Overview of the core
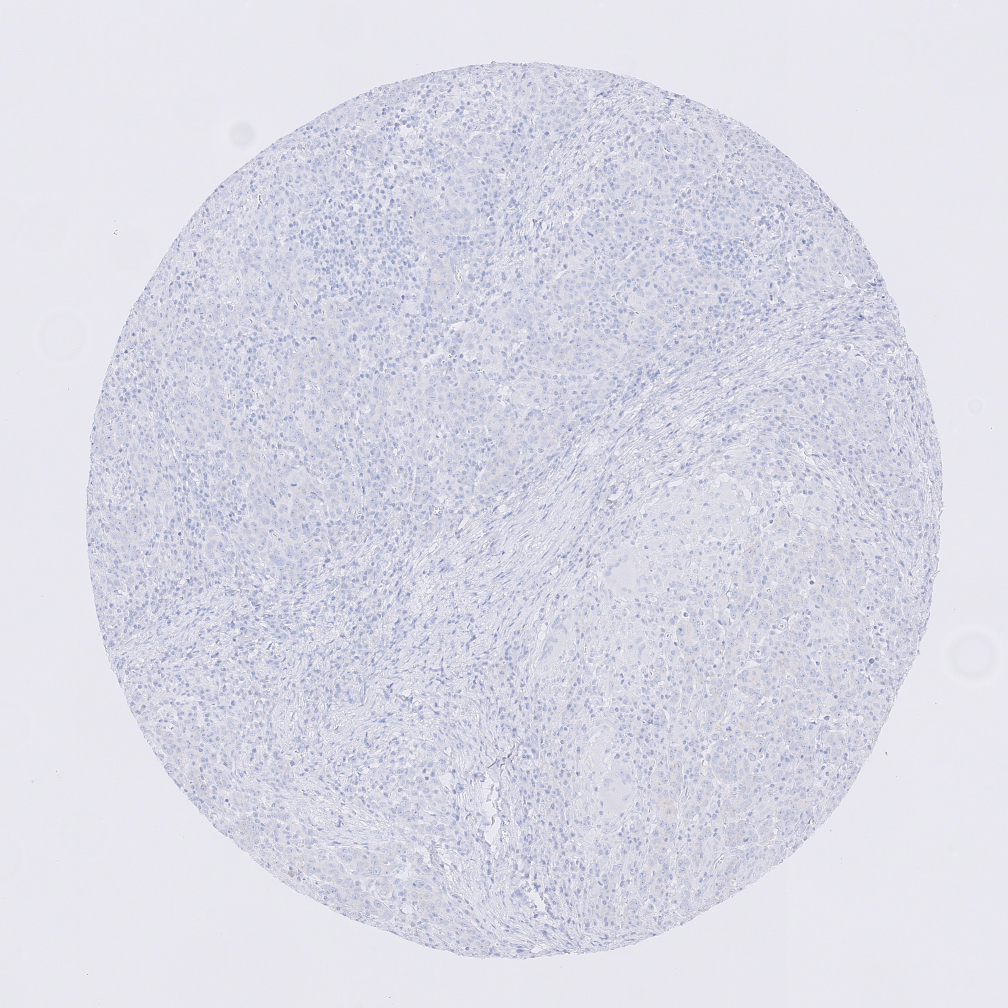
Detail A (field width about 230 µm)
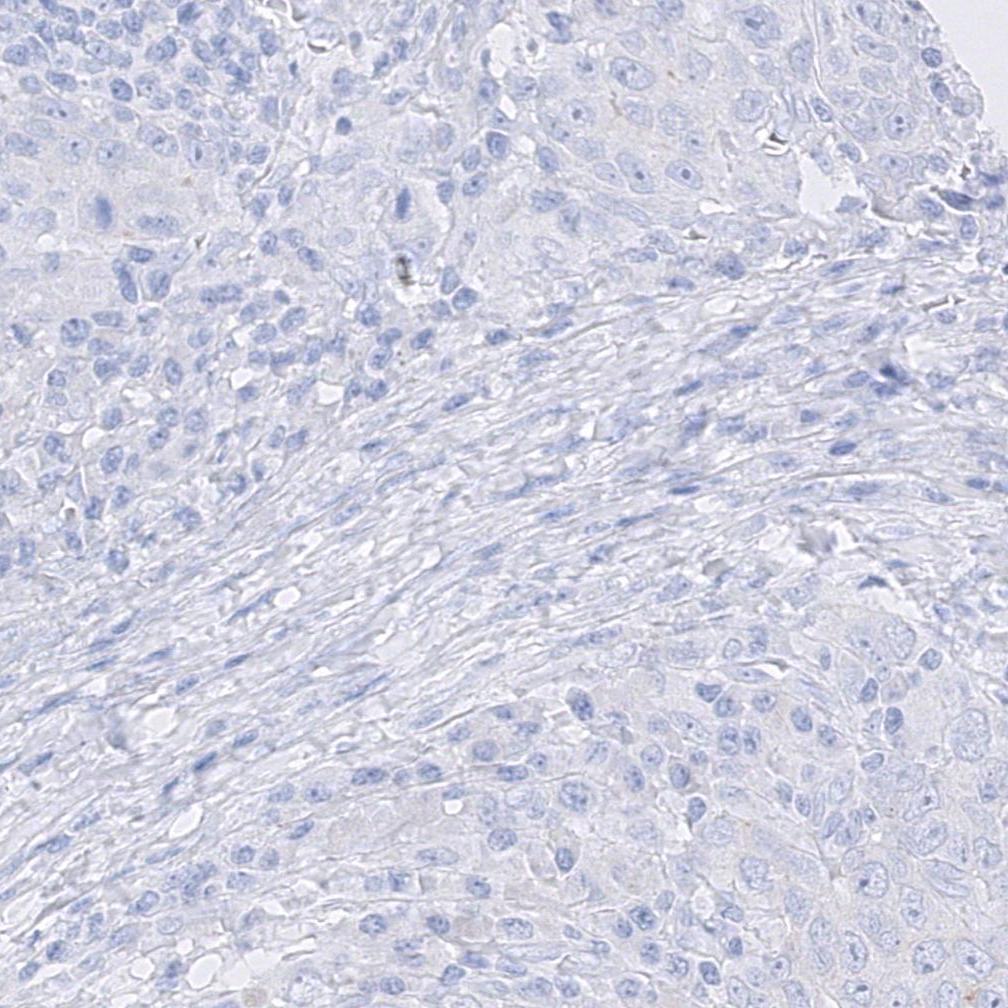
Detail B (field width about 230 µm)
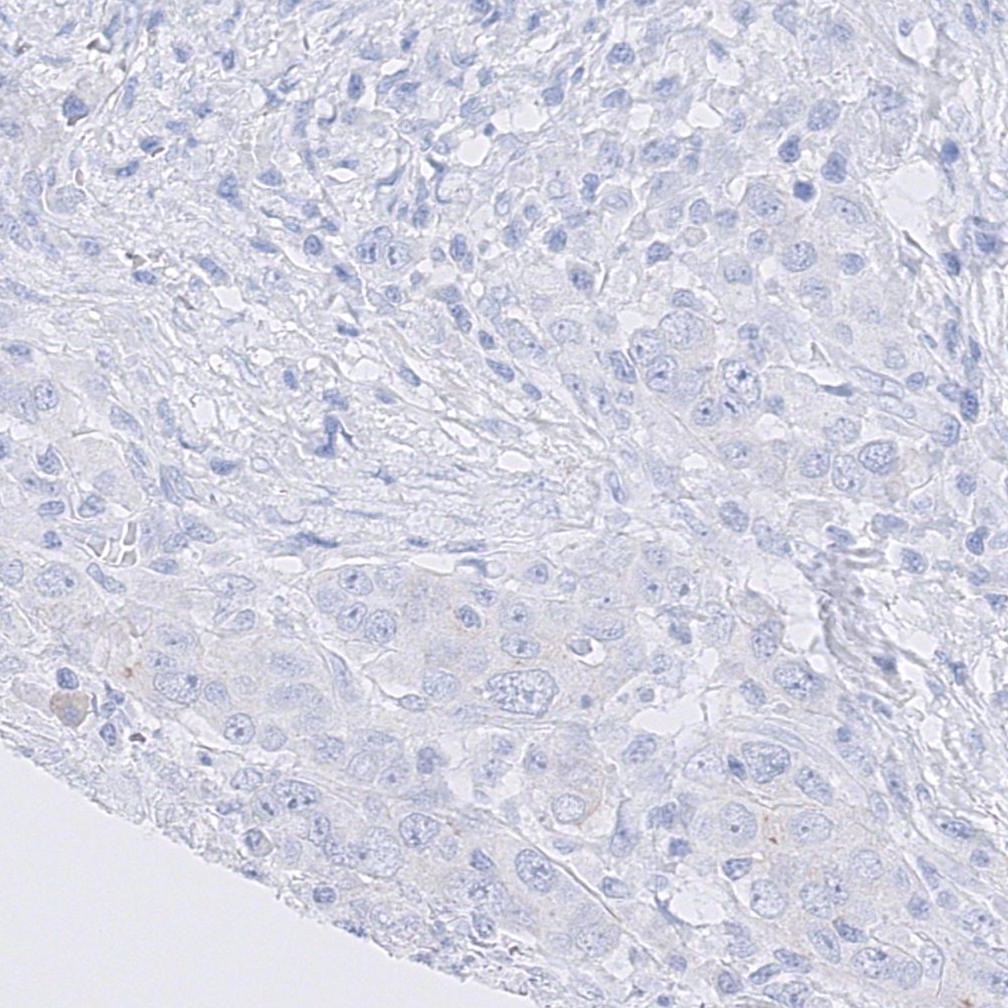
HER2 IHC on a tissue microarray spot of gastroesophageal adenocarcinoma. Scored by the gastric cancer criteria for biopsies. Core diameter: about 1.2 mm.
Negative for HER2 by immunohistochemistry (score 0).